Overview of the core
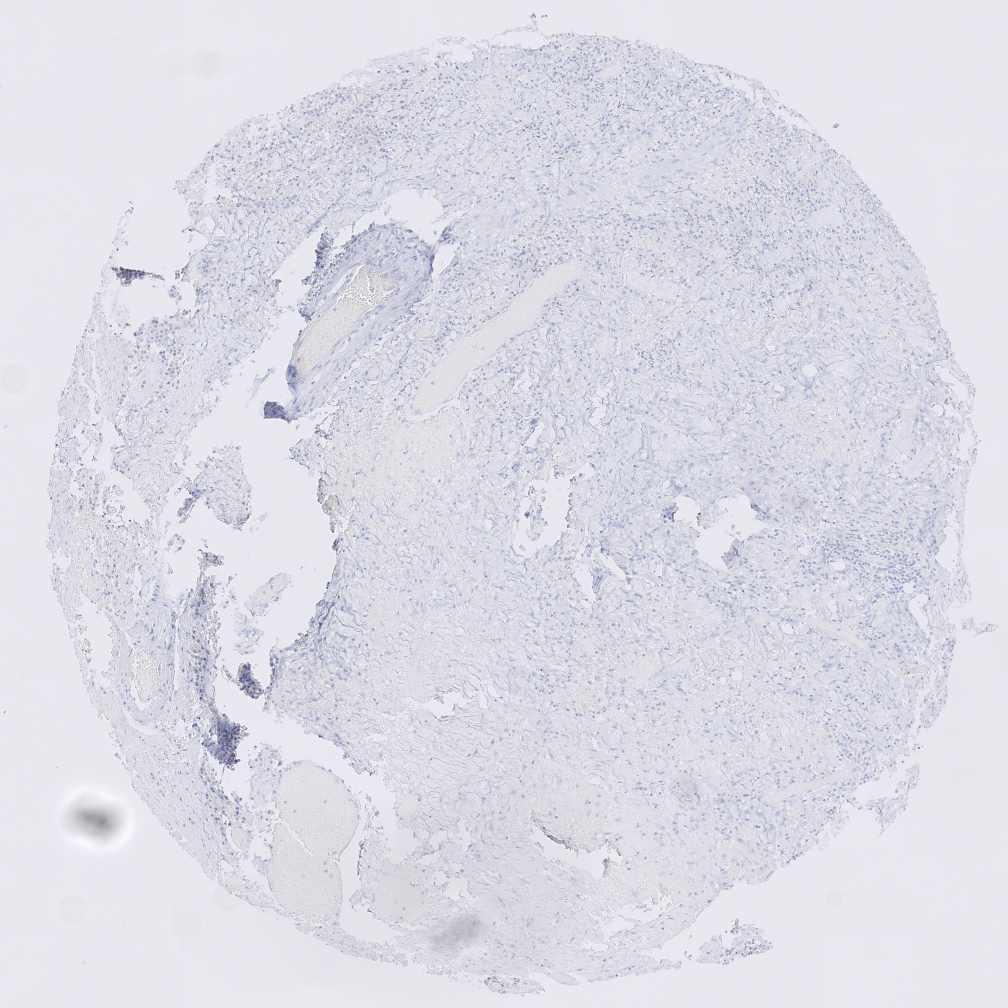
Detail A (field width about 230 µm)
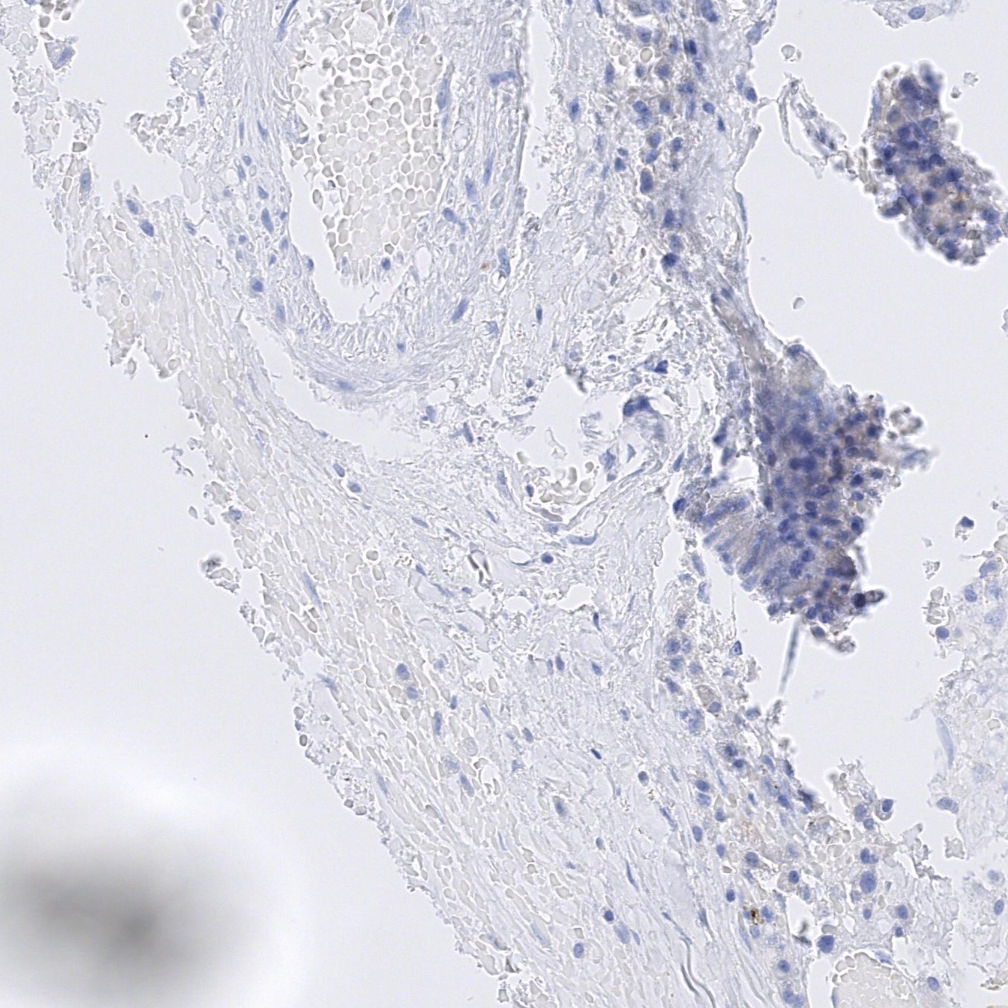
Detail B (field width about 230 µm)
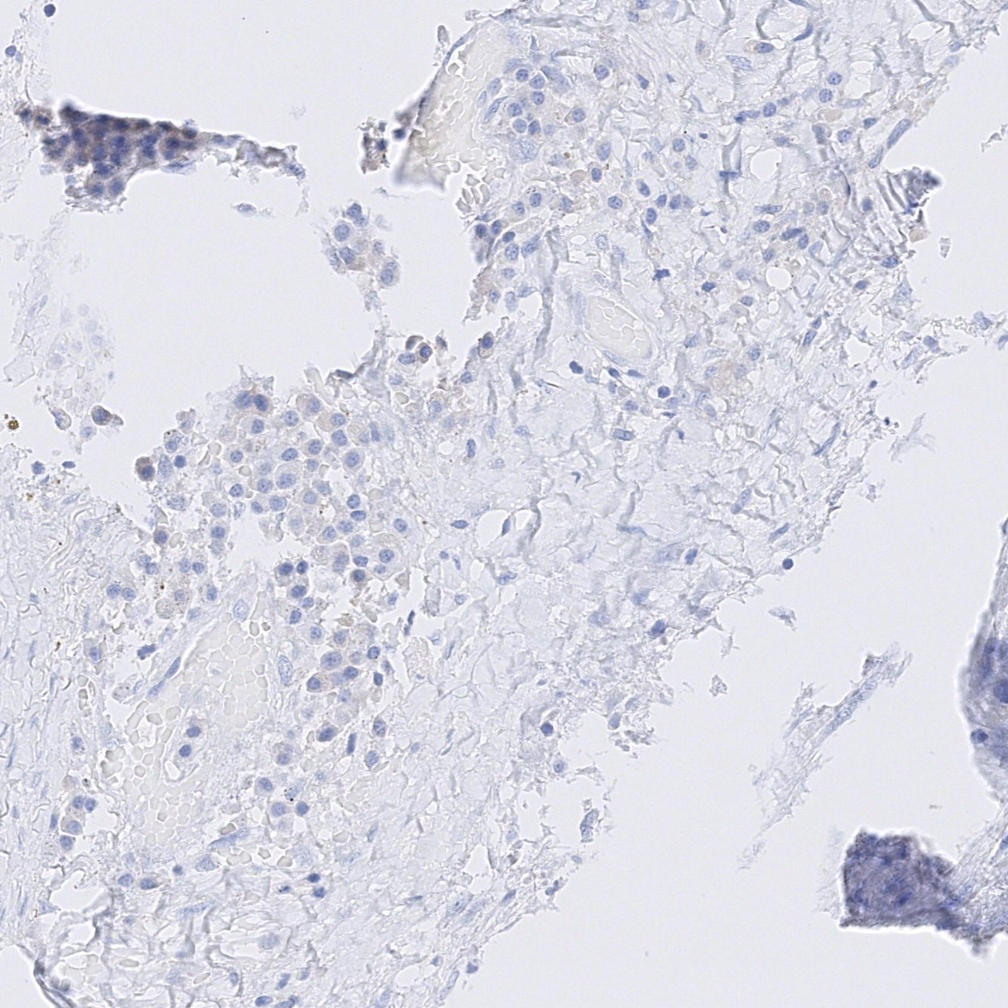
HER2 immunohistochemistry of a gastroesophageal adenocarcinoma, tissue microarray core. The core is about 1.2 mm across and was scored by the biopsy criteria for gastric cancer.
The core is HER2-negative.